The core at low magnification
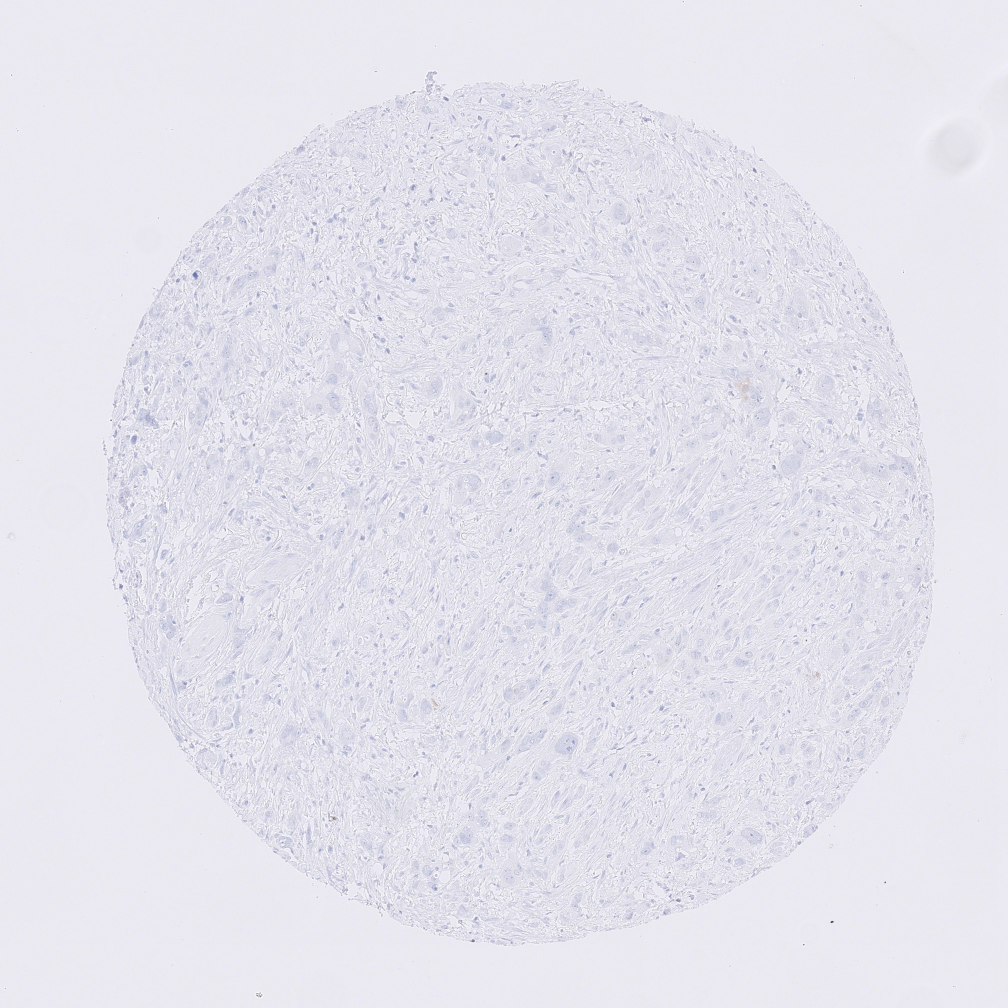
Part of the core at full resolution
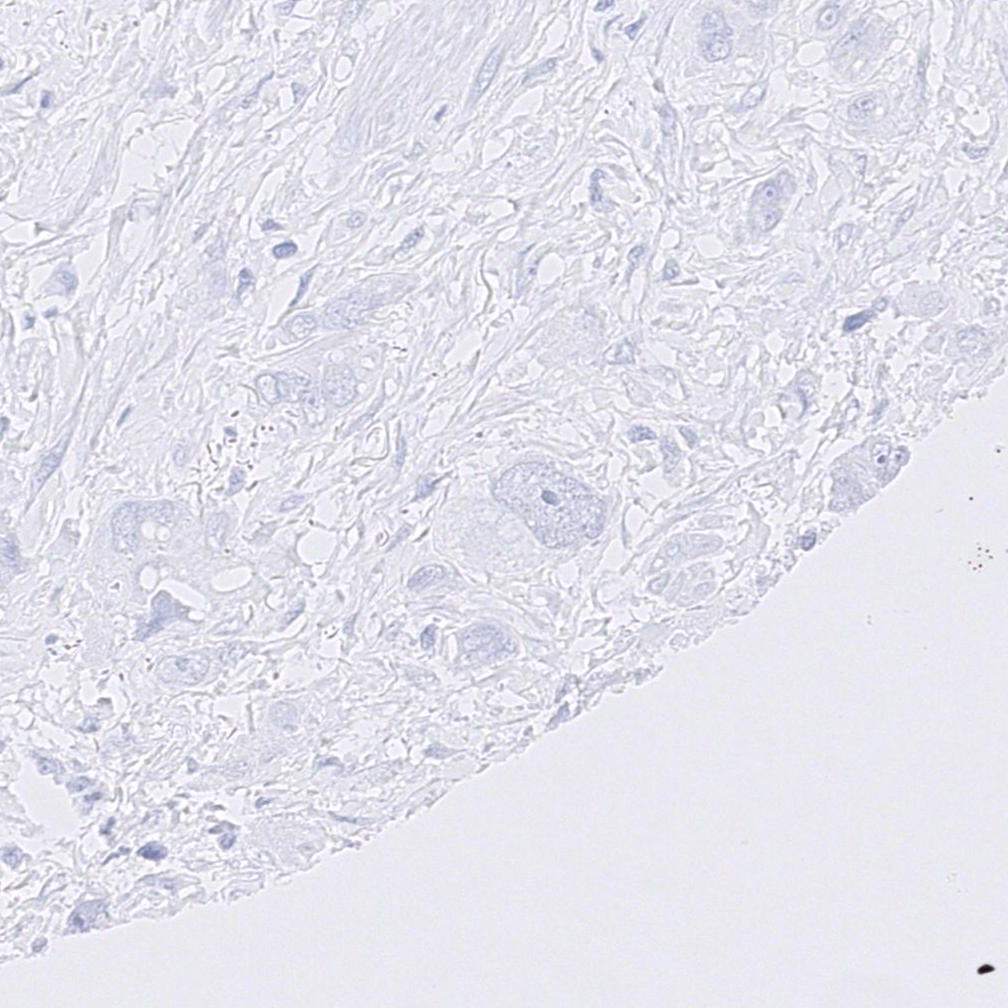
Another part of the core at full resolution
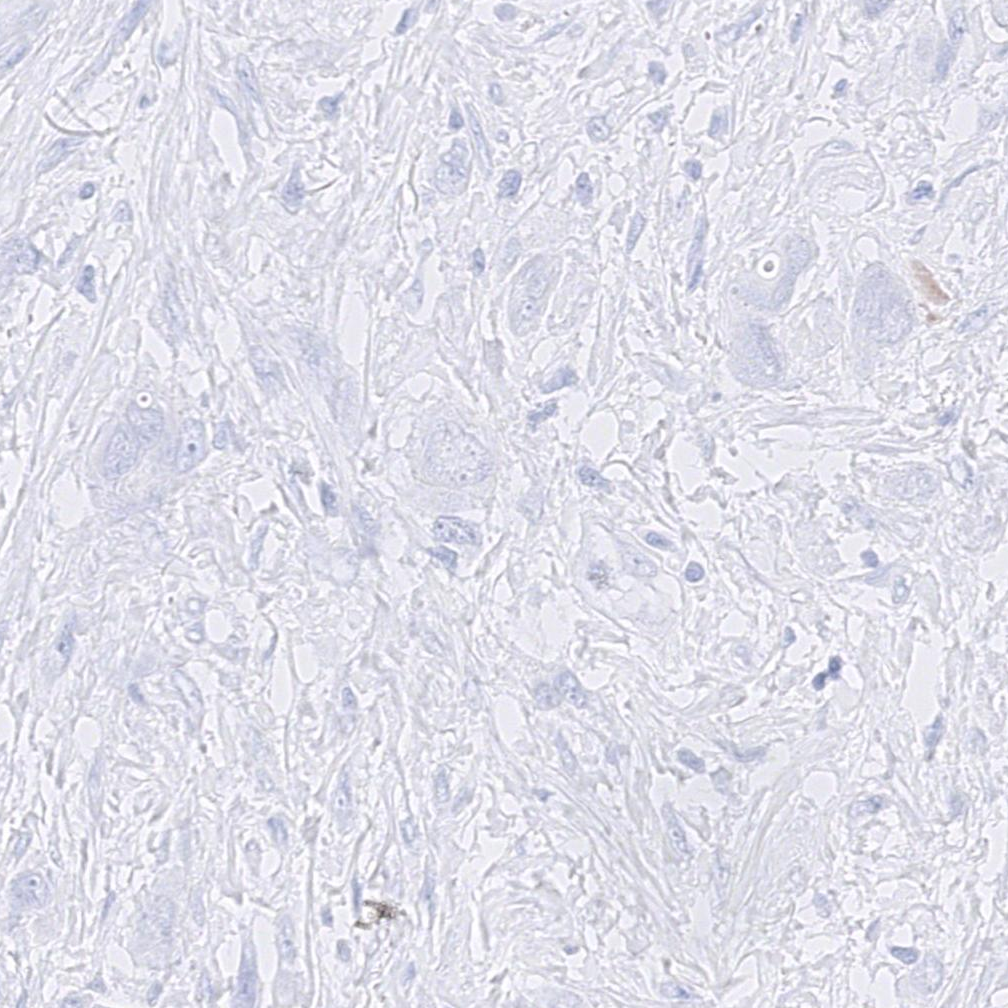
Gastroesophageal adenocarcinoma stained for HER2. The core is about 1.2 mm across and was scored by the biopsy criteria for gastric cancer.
HER2 IHC score: 0
Interpretation: negative